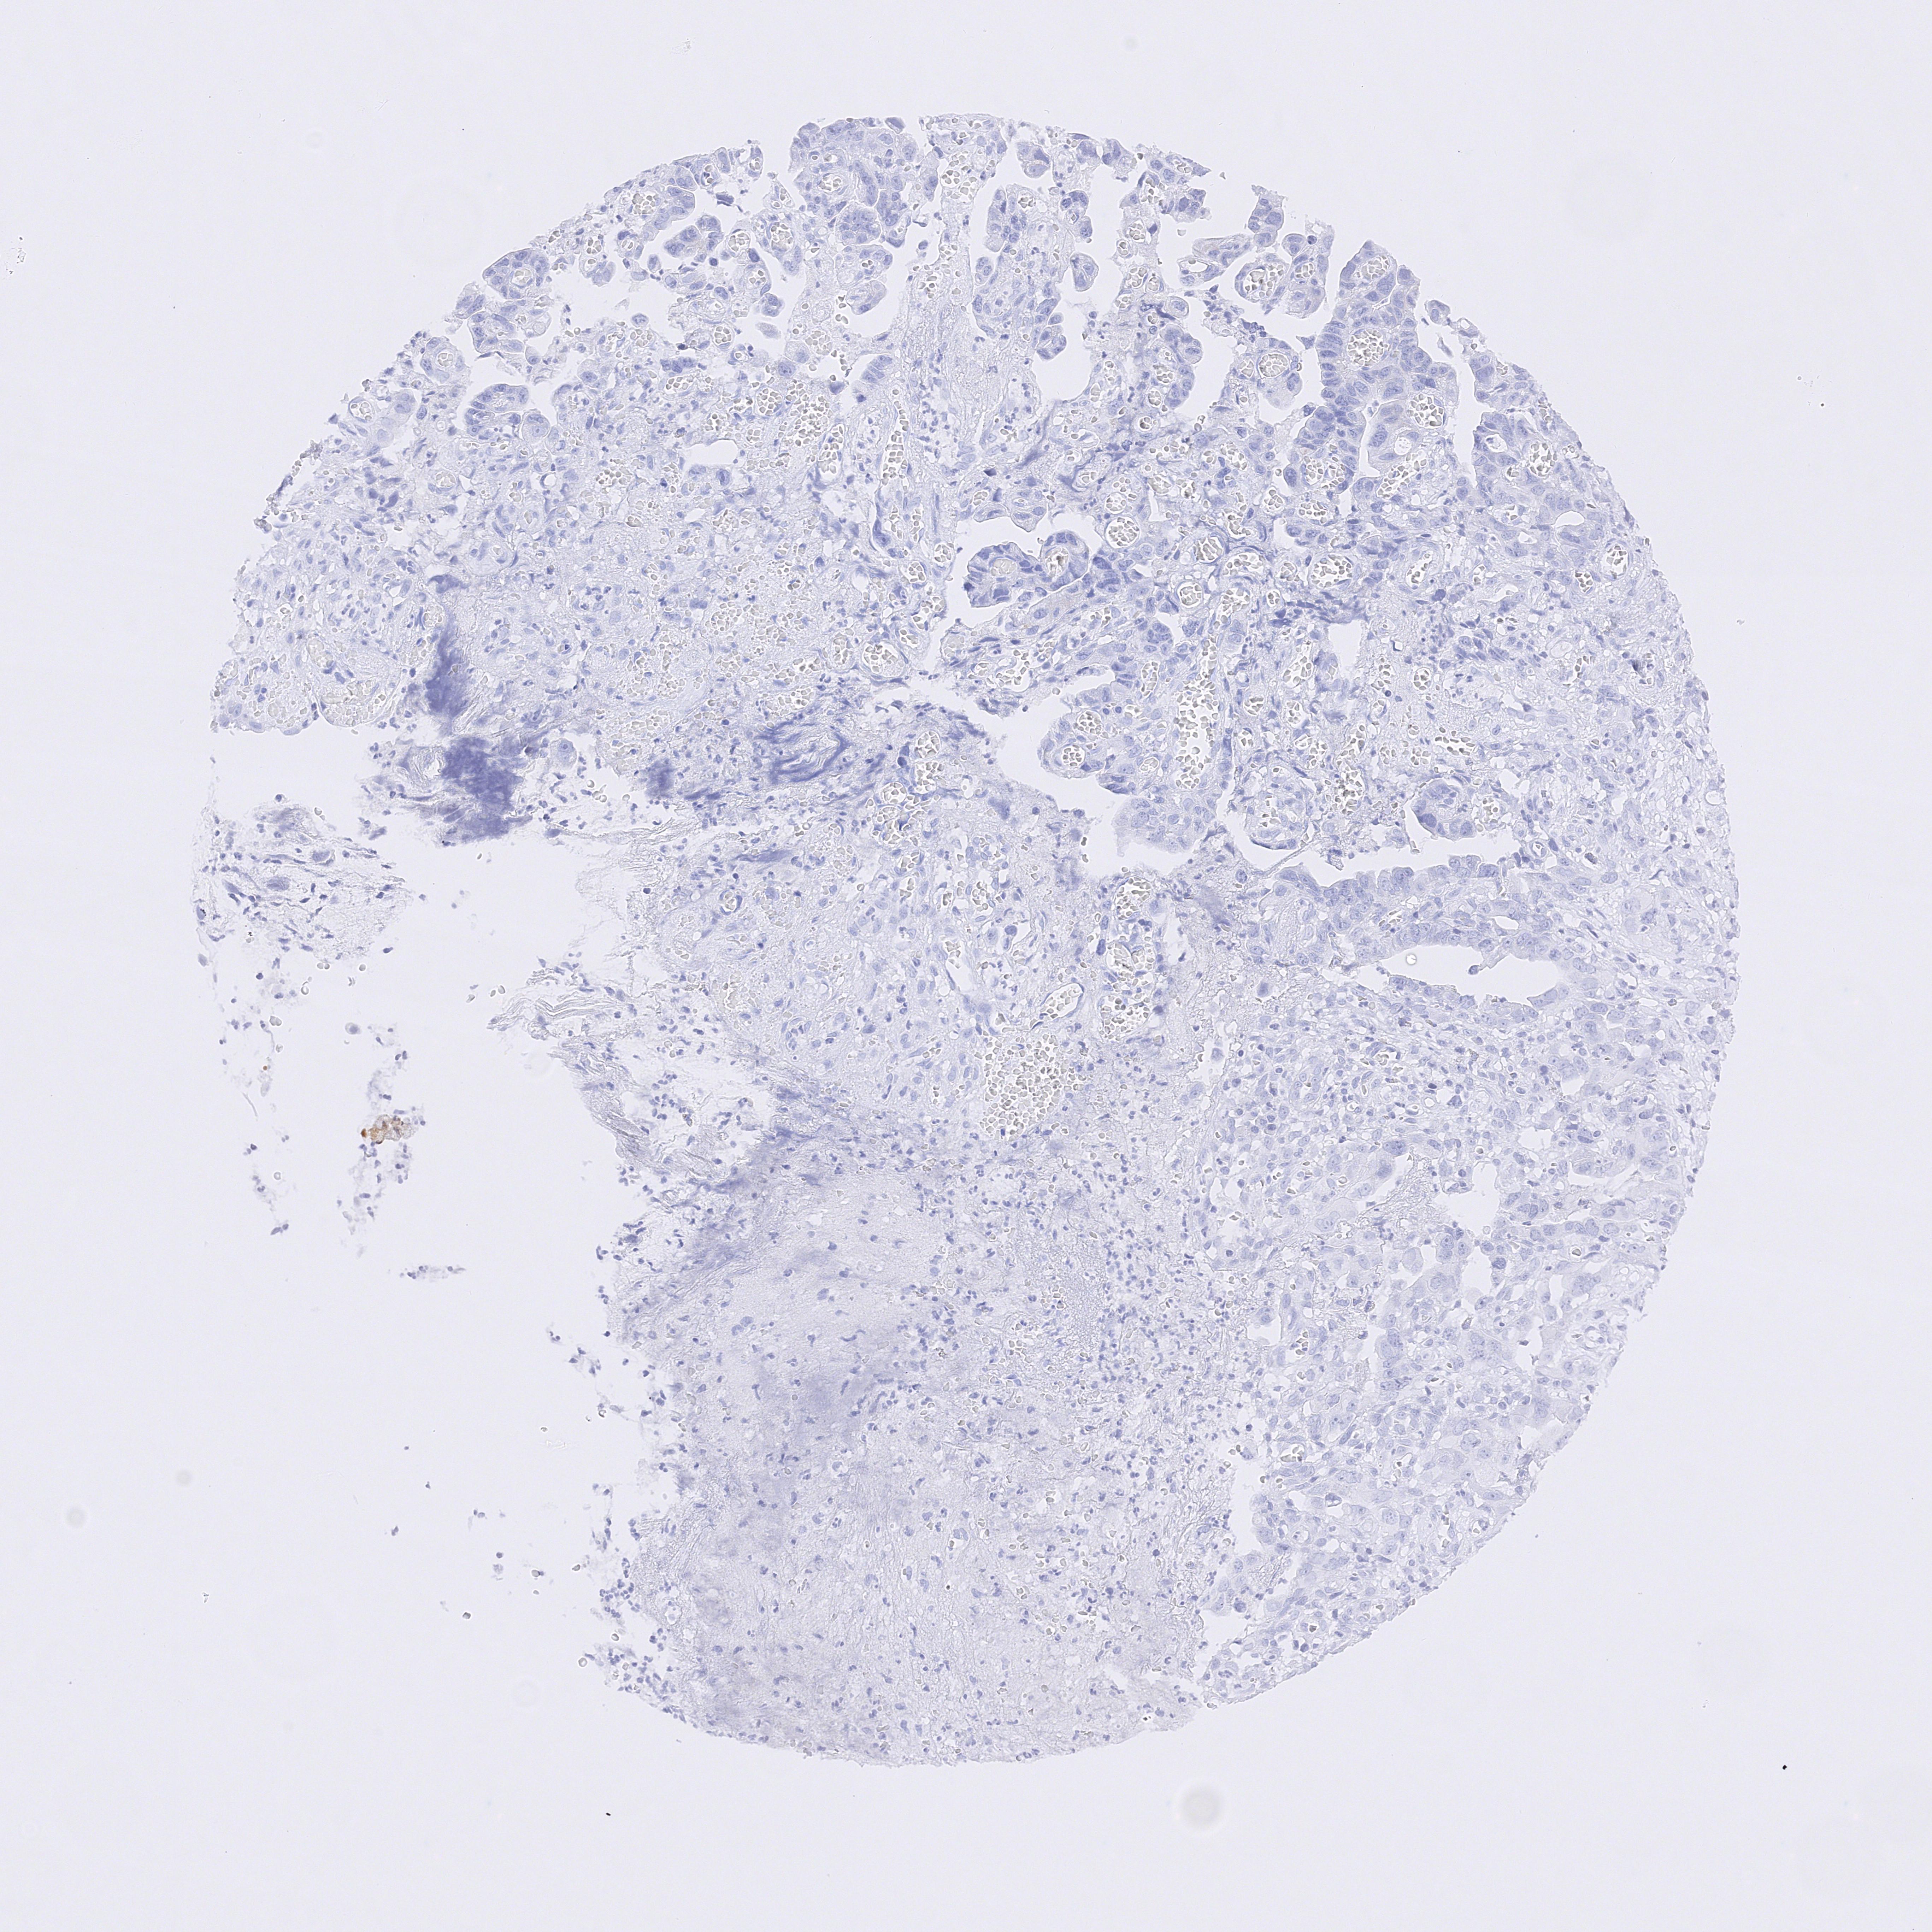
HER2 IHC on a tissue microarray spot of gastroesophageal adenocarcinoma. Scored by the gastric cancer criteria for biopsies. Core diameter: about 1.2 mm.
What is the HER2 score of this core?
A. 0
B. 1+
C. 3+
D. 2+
A. 0